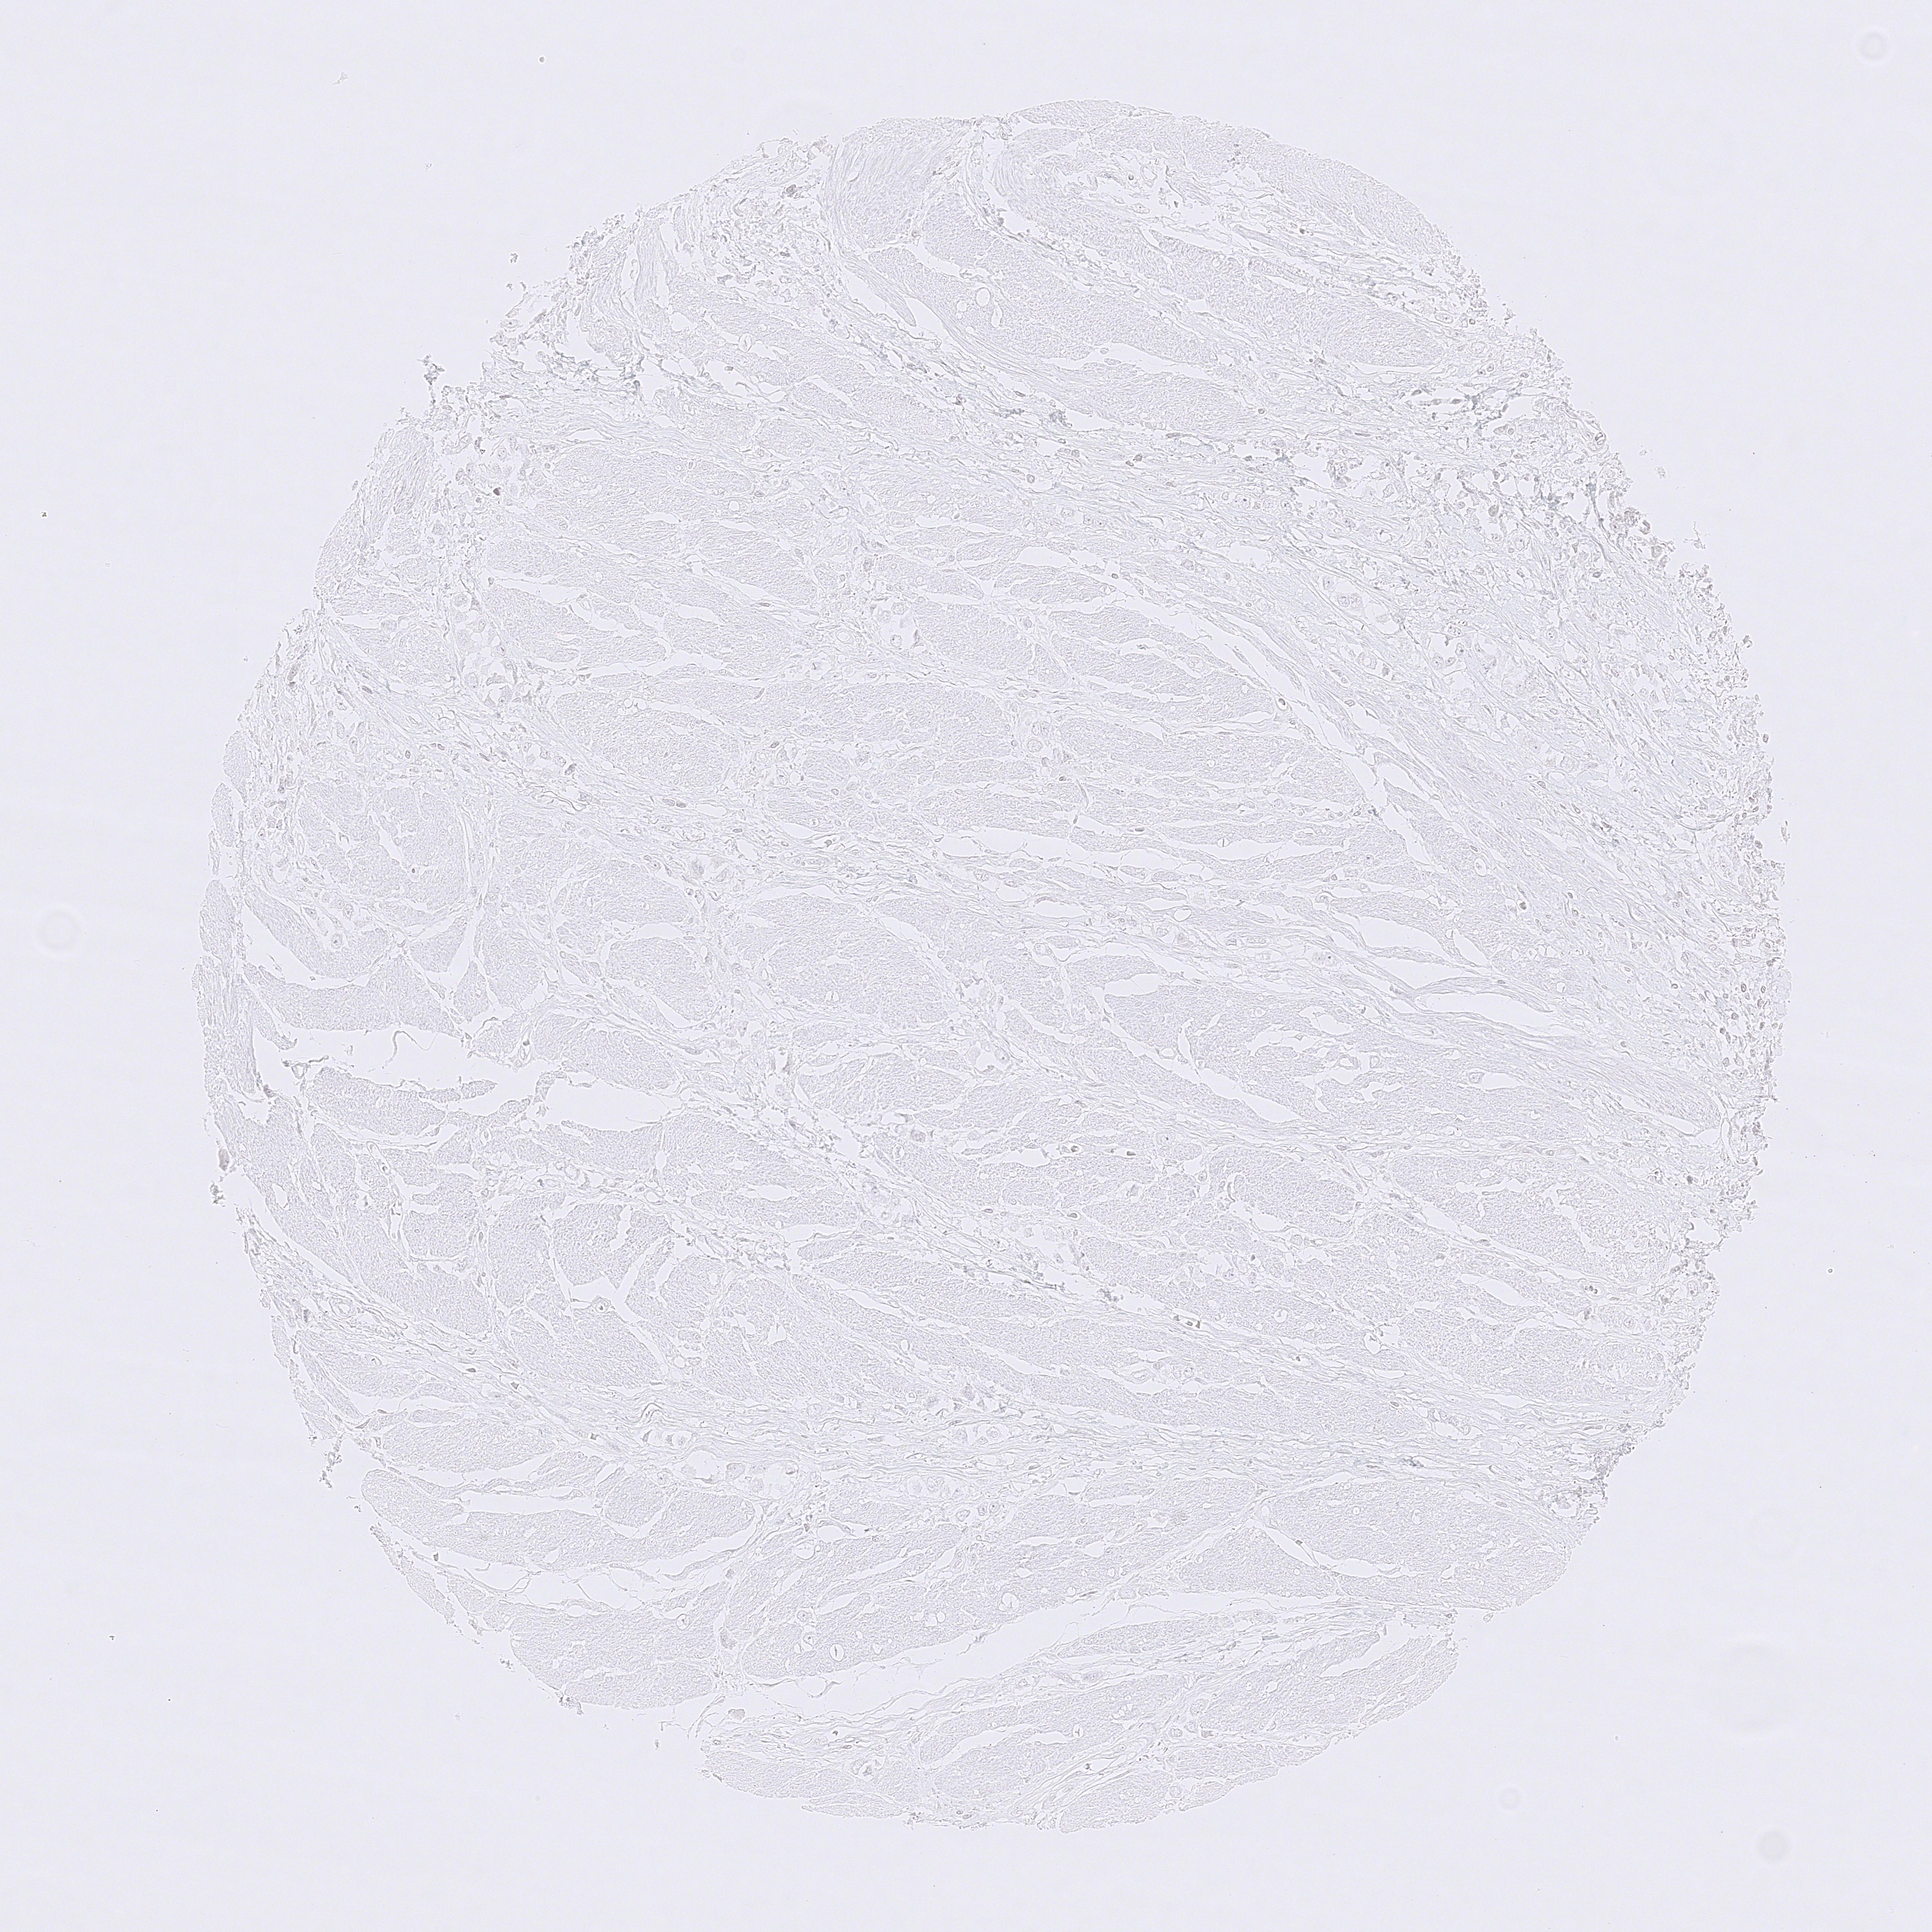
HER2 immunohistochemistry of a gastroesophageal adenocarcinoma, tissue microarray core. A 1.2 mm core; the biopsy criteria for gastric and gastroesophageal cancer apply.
IHC score: 0
Interpretation: negative